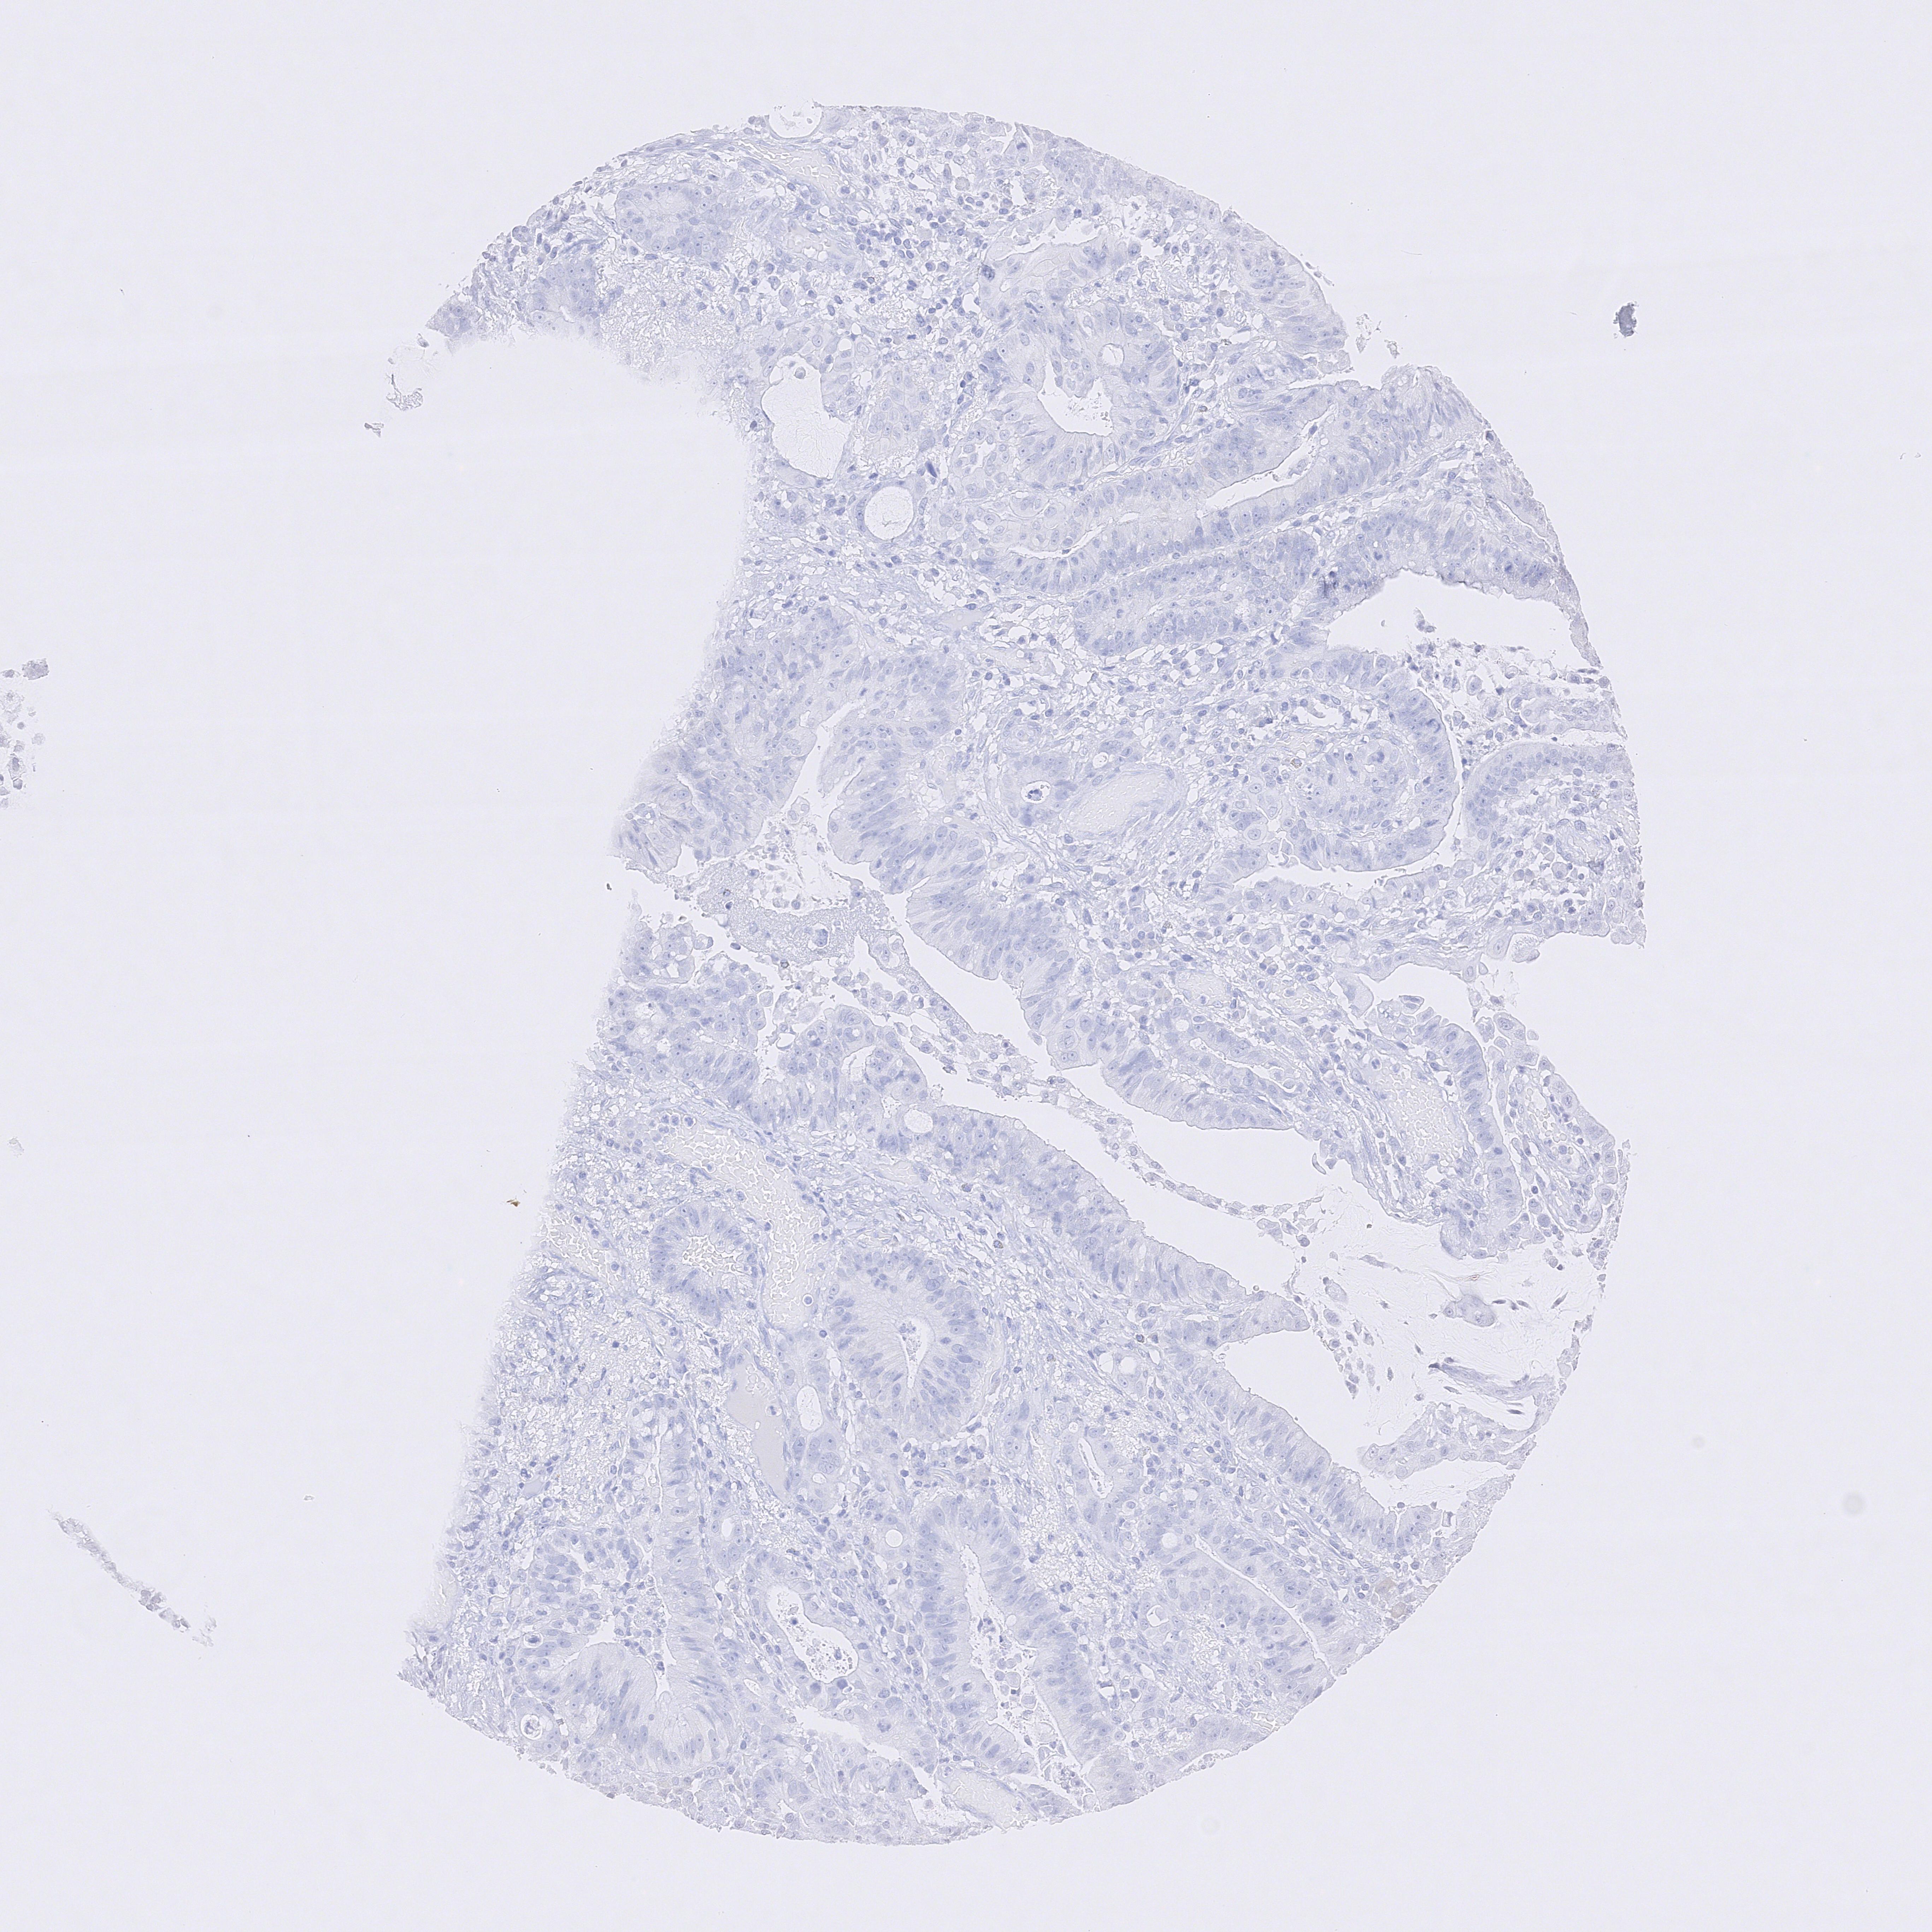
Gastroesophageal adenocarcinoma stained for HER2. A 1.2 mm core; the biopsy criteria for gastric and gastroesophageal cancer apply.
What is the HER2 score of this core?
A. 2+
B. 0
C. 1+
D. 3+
B. 0